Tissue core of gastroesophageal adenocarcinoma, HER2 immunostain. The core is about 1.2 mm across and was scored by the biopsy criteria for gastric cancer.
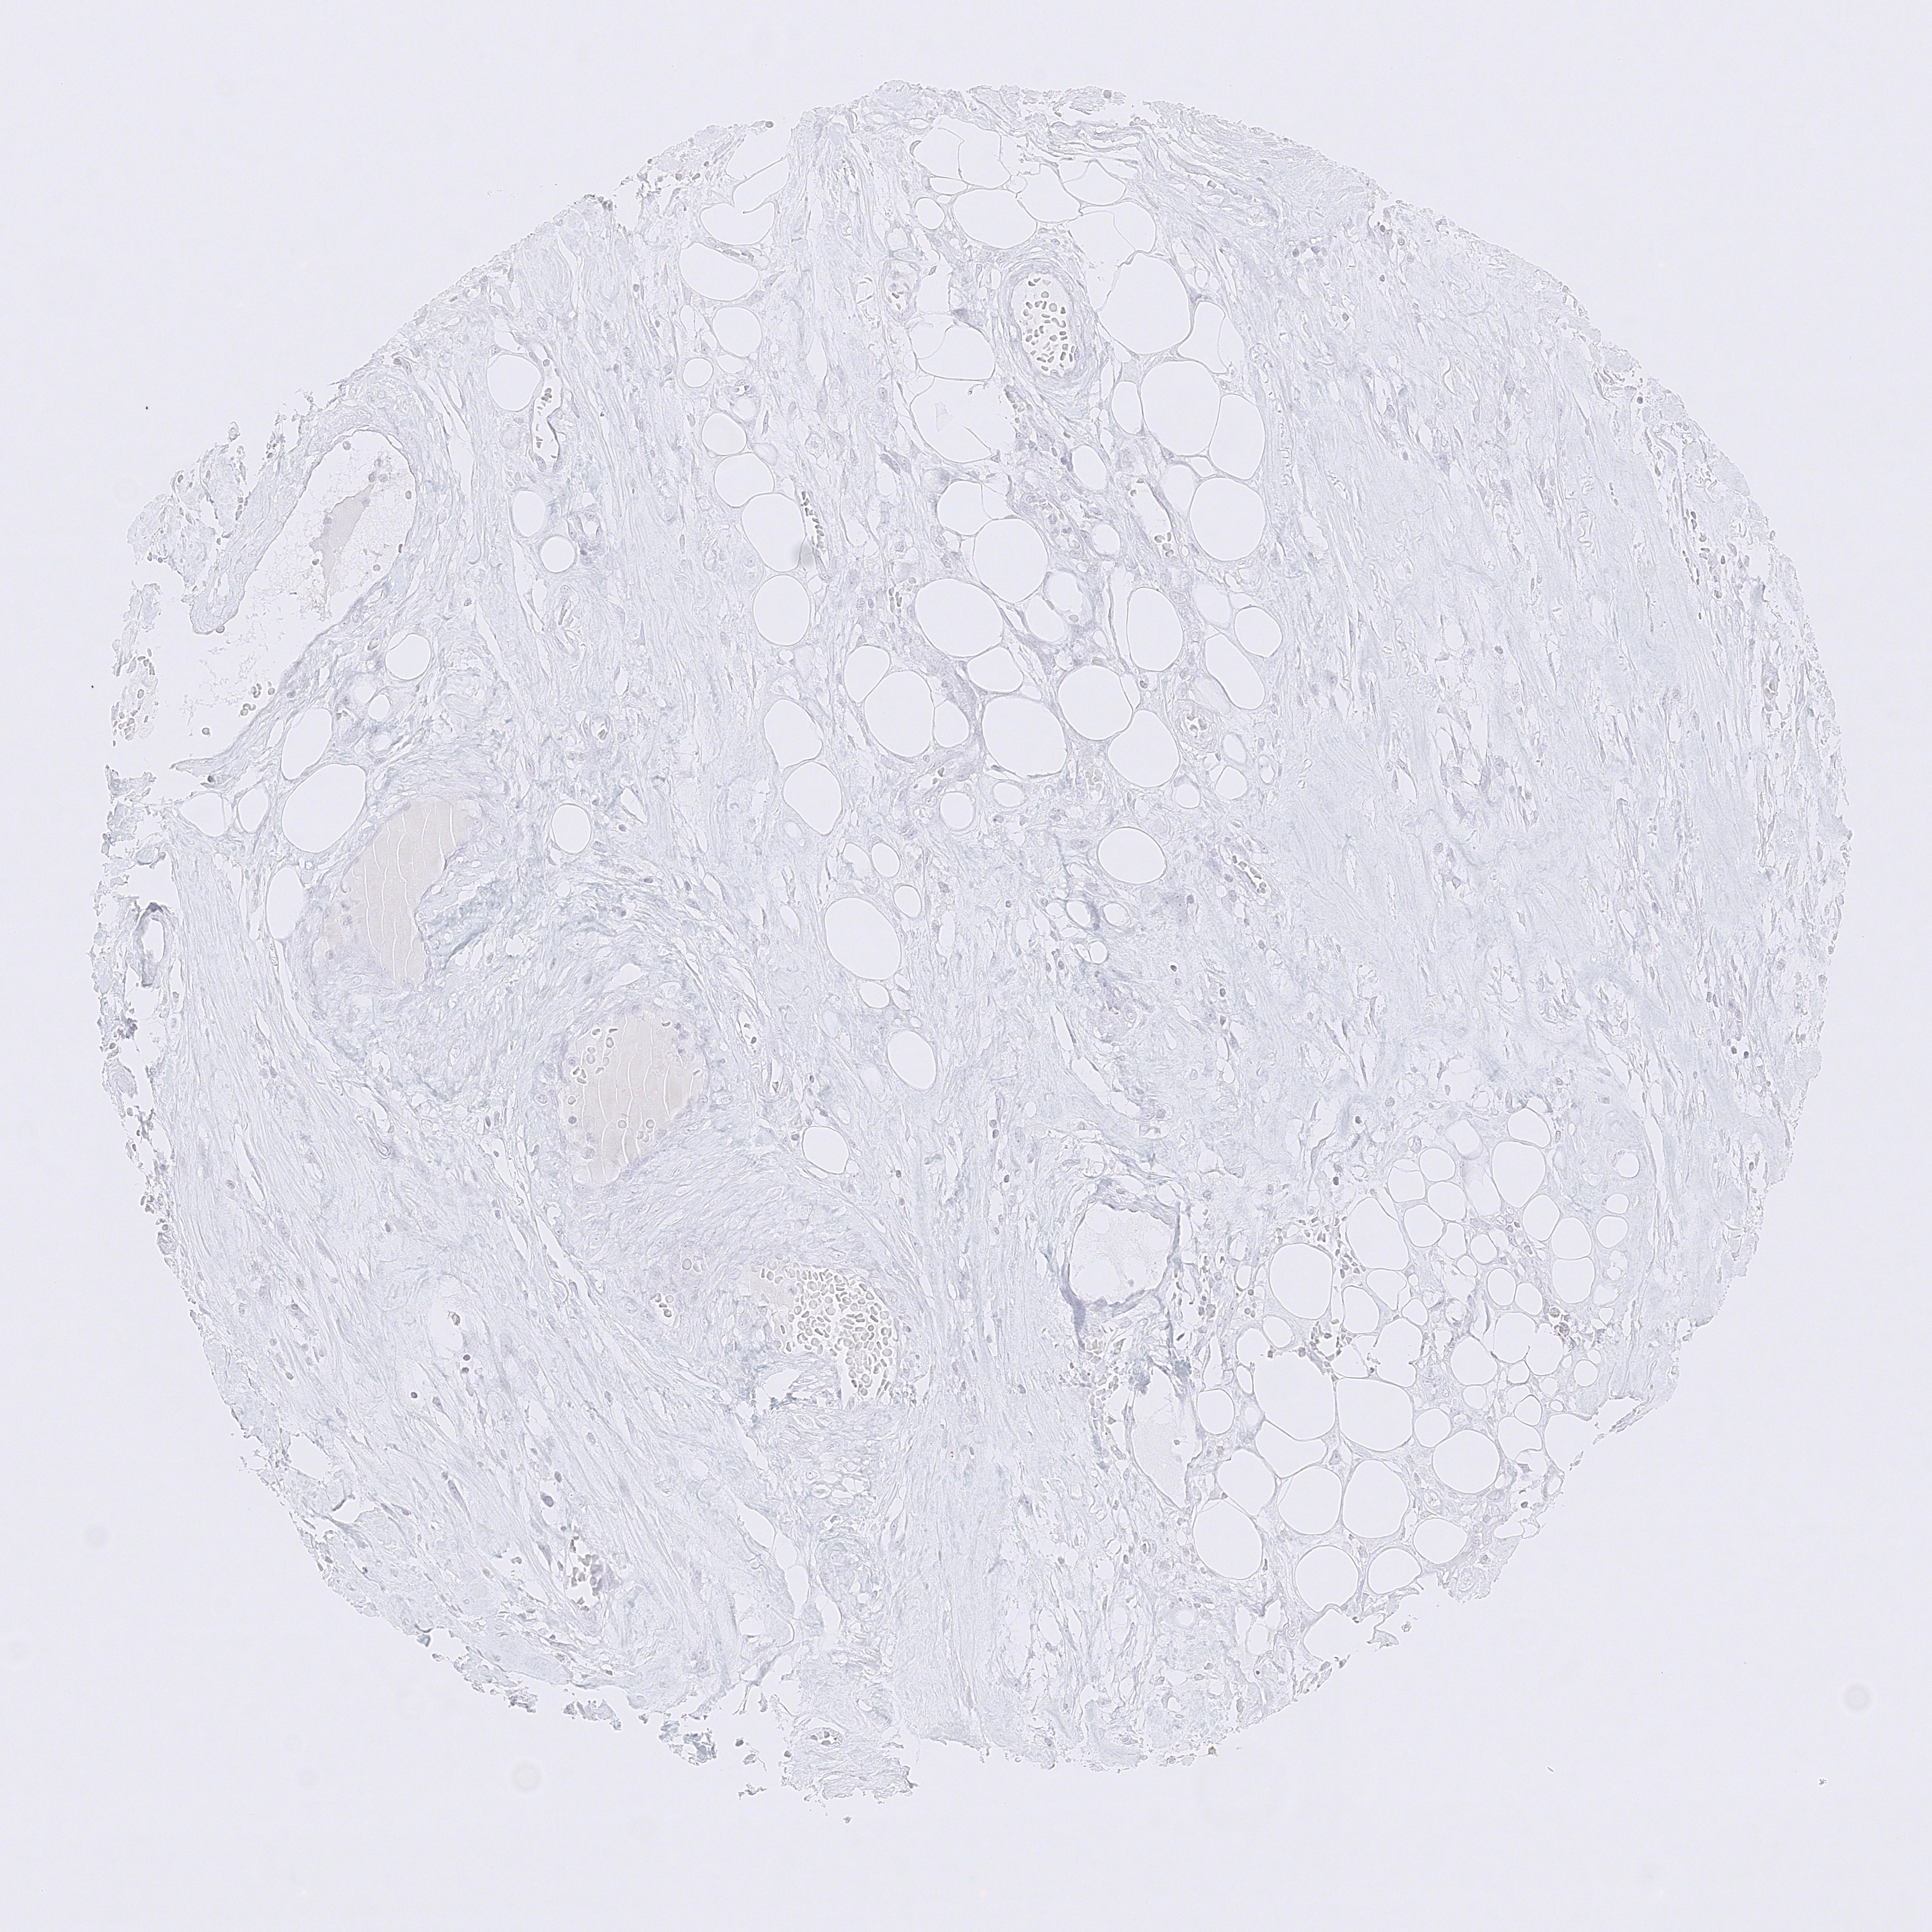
IHC score: 0, negative. This score means no group of 5 or more tumor cells with membrane staining.